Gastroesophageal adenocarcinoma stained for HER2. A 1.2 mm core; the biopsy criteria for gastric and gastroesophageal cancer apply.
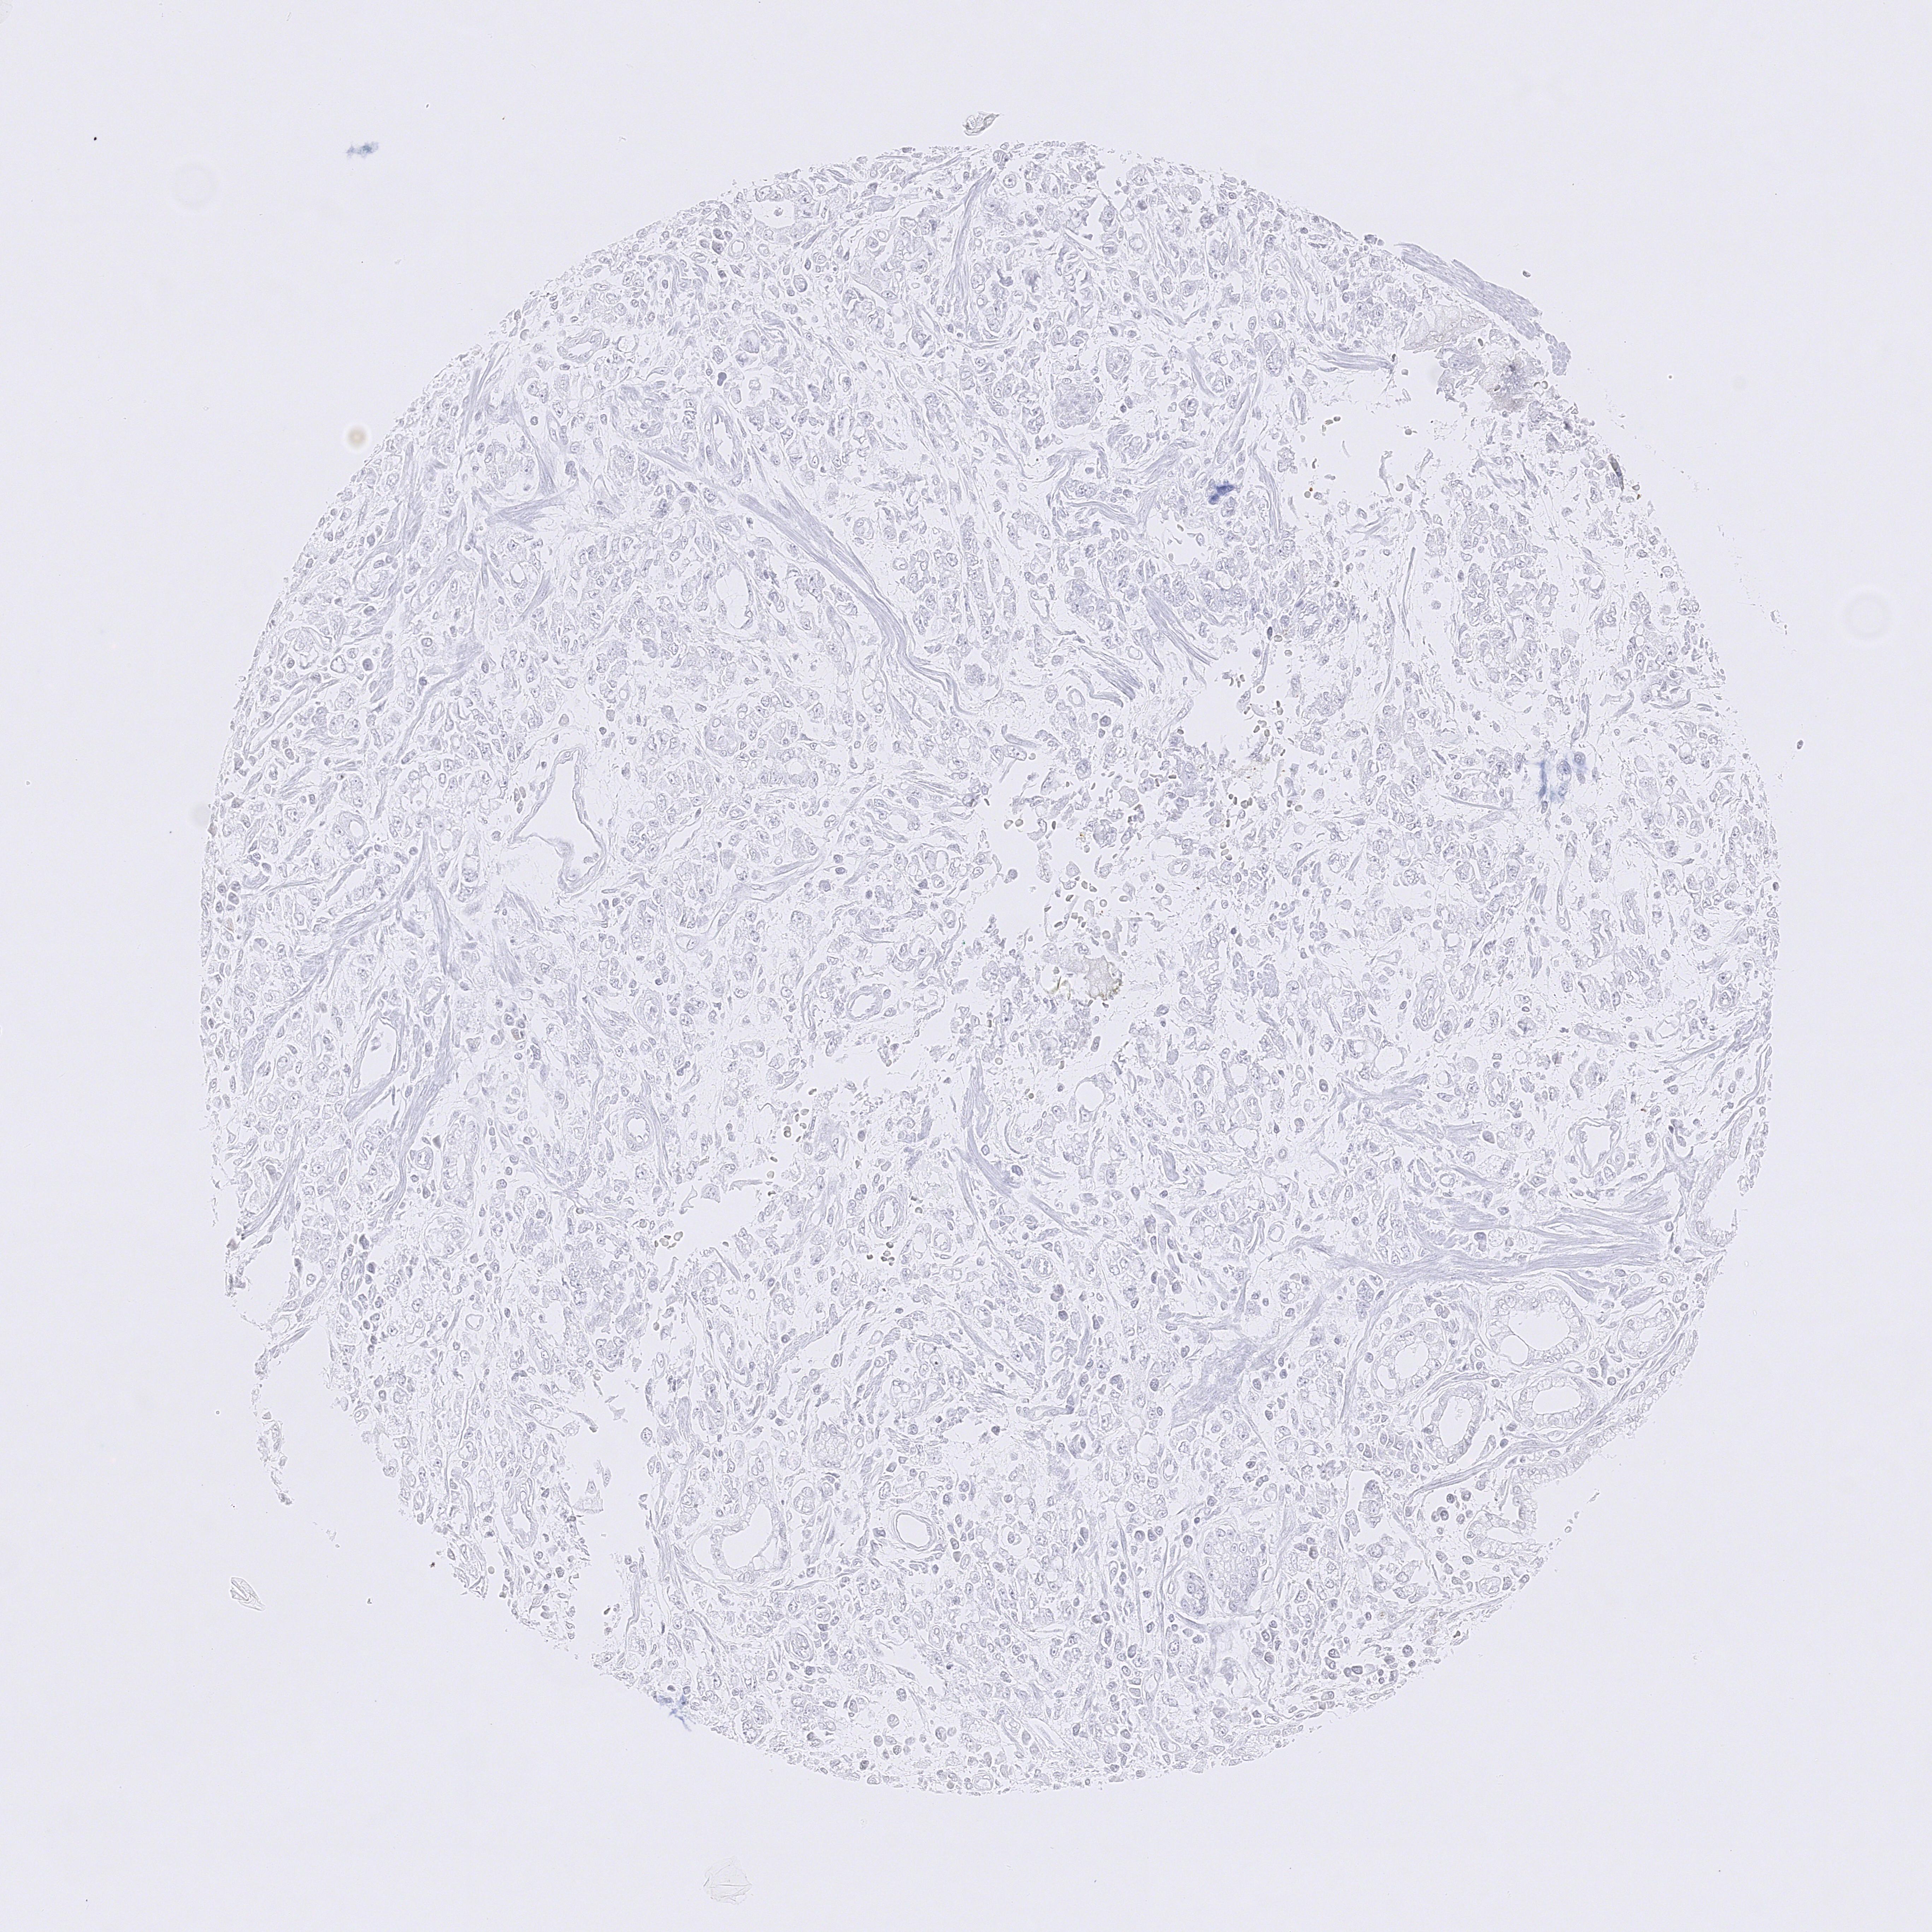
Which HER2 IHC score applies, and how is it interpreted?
Score 0, which is negative.